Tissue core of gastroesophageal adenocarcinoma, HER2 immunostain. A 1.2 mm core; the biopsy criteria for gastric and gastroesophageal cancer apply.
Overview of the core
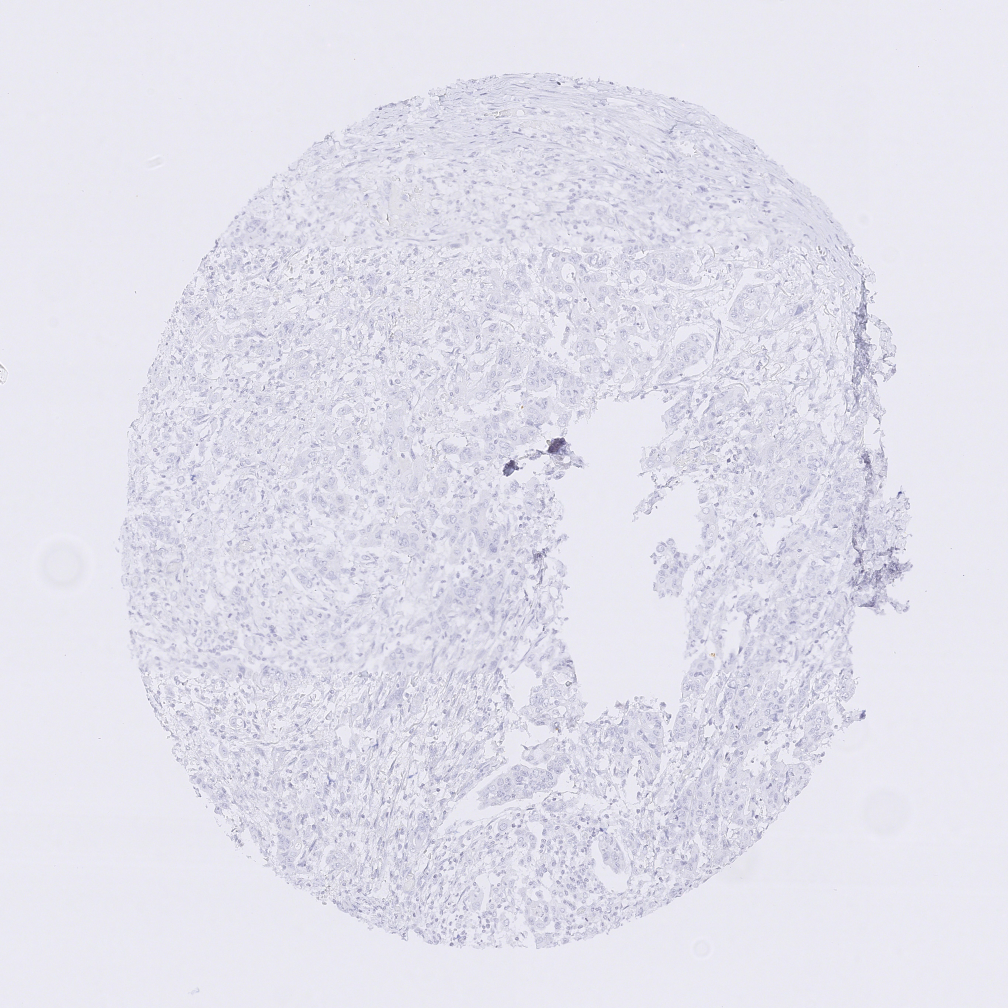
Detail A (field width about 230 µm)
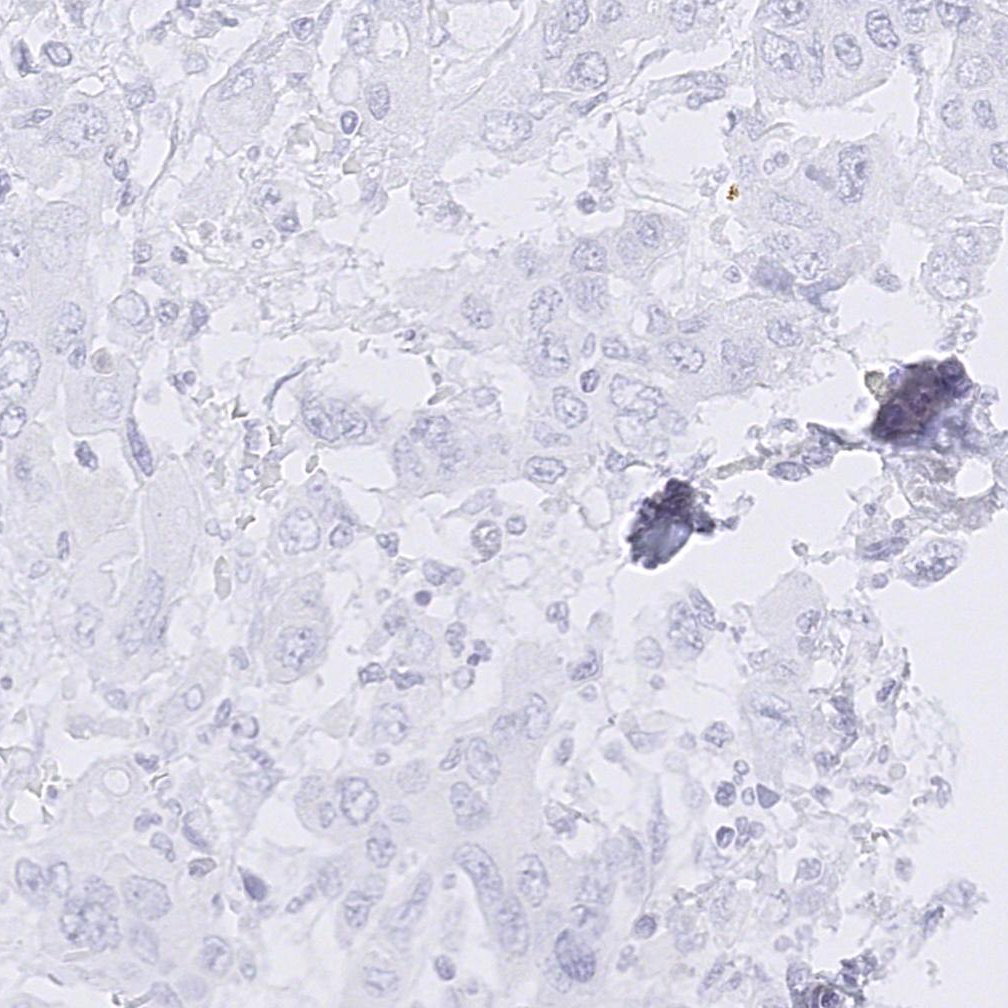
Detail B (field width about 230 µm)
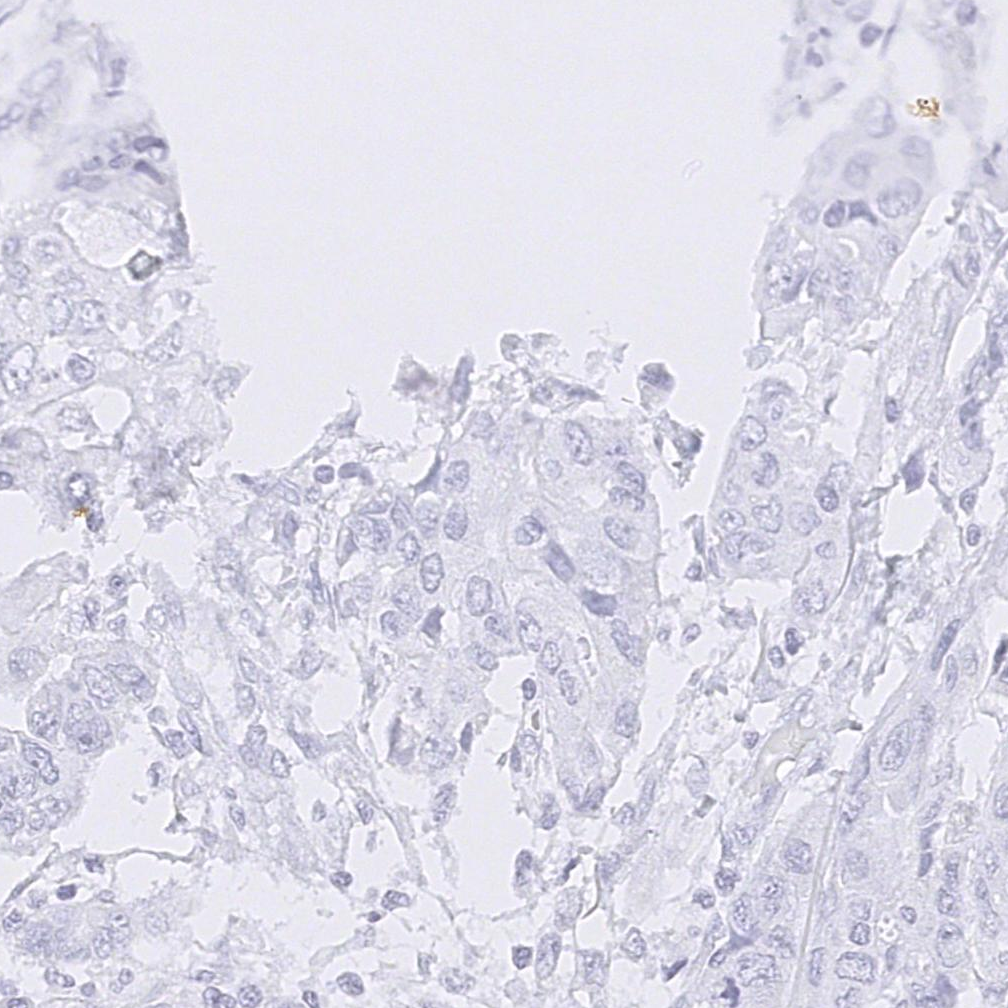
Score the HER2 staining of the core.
Negative for HER2 by immunohistochemistry (score 0).